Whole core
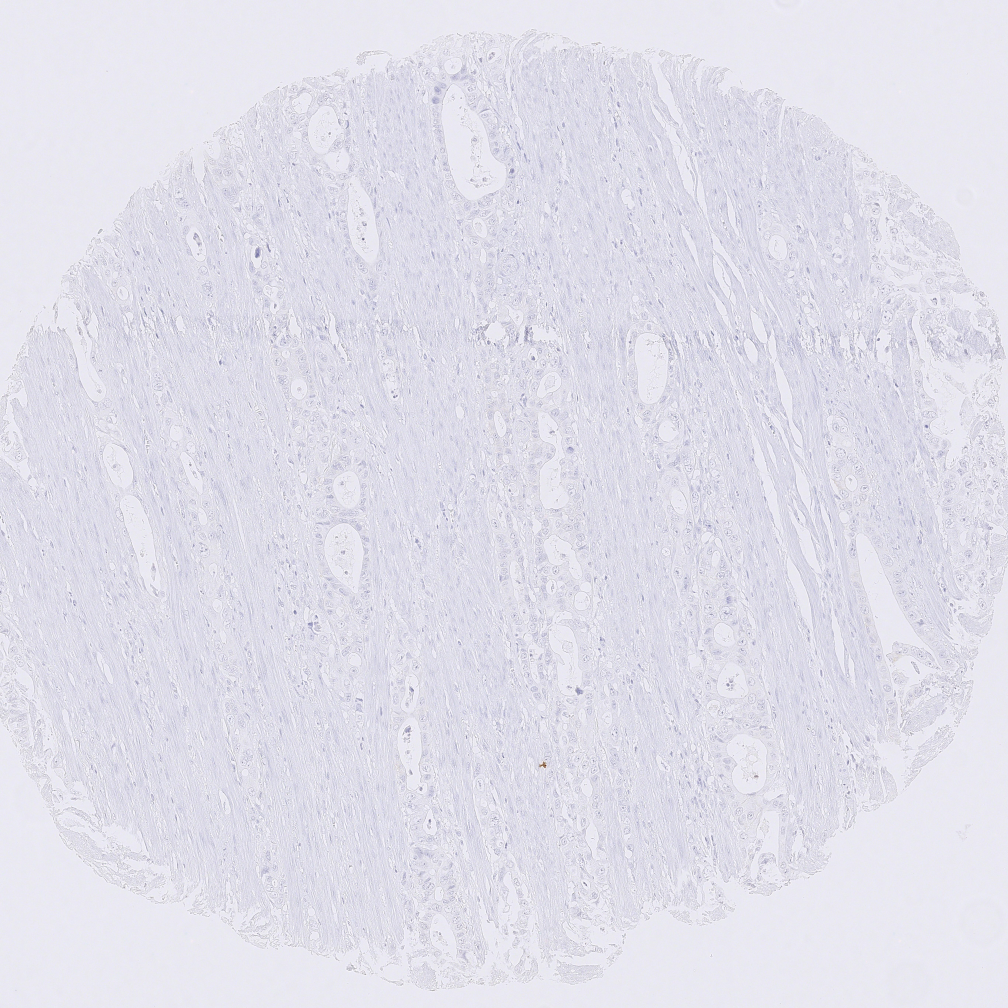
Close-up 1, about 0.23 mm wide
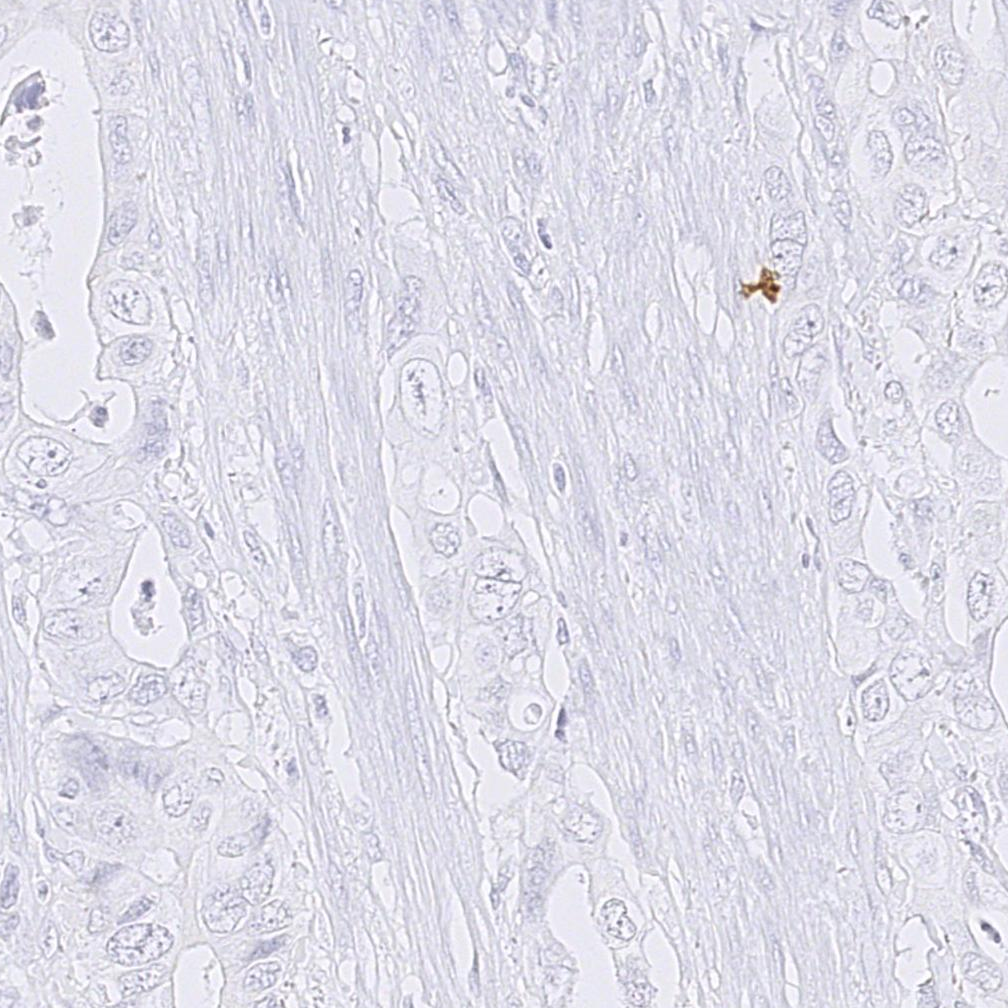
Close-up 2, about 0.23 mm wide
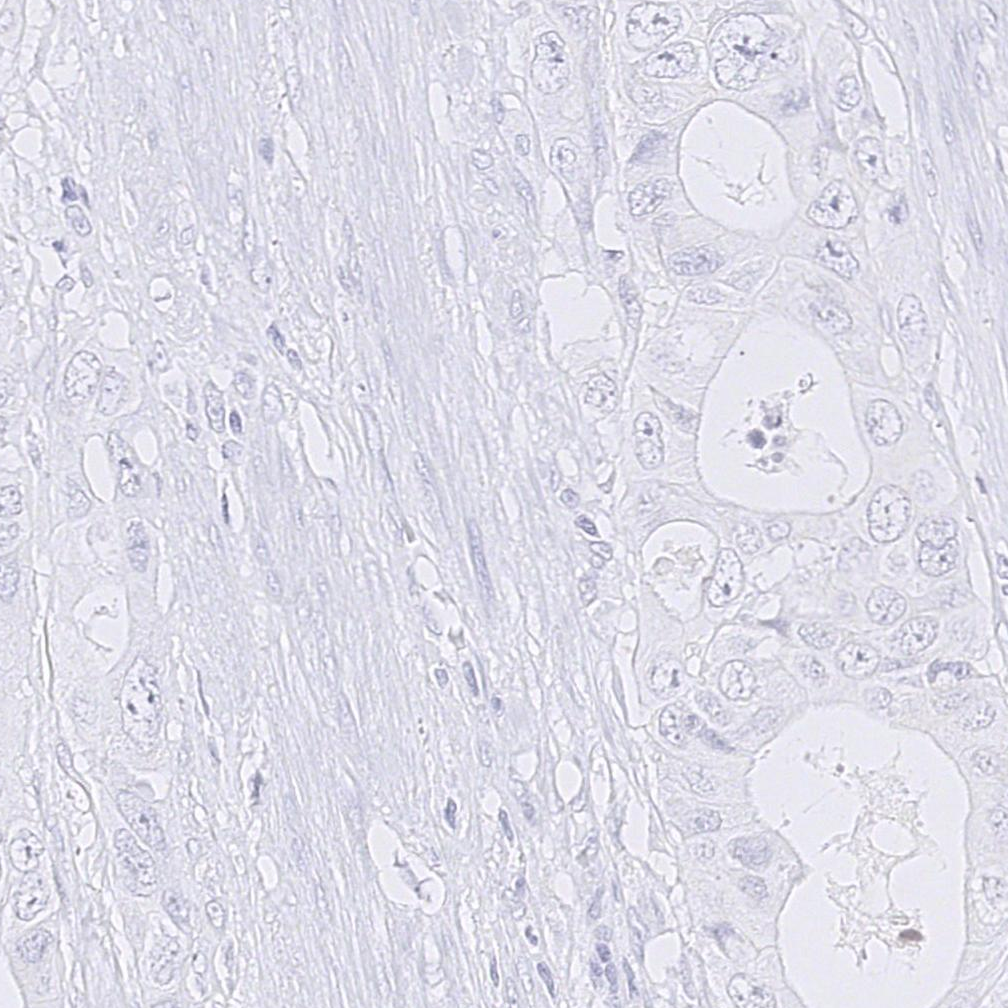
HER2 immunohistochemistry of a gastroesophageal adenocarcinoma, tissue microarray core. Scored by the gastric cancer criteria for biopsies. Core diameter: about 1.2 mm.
IHC score 0, negative.